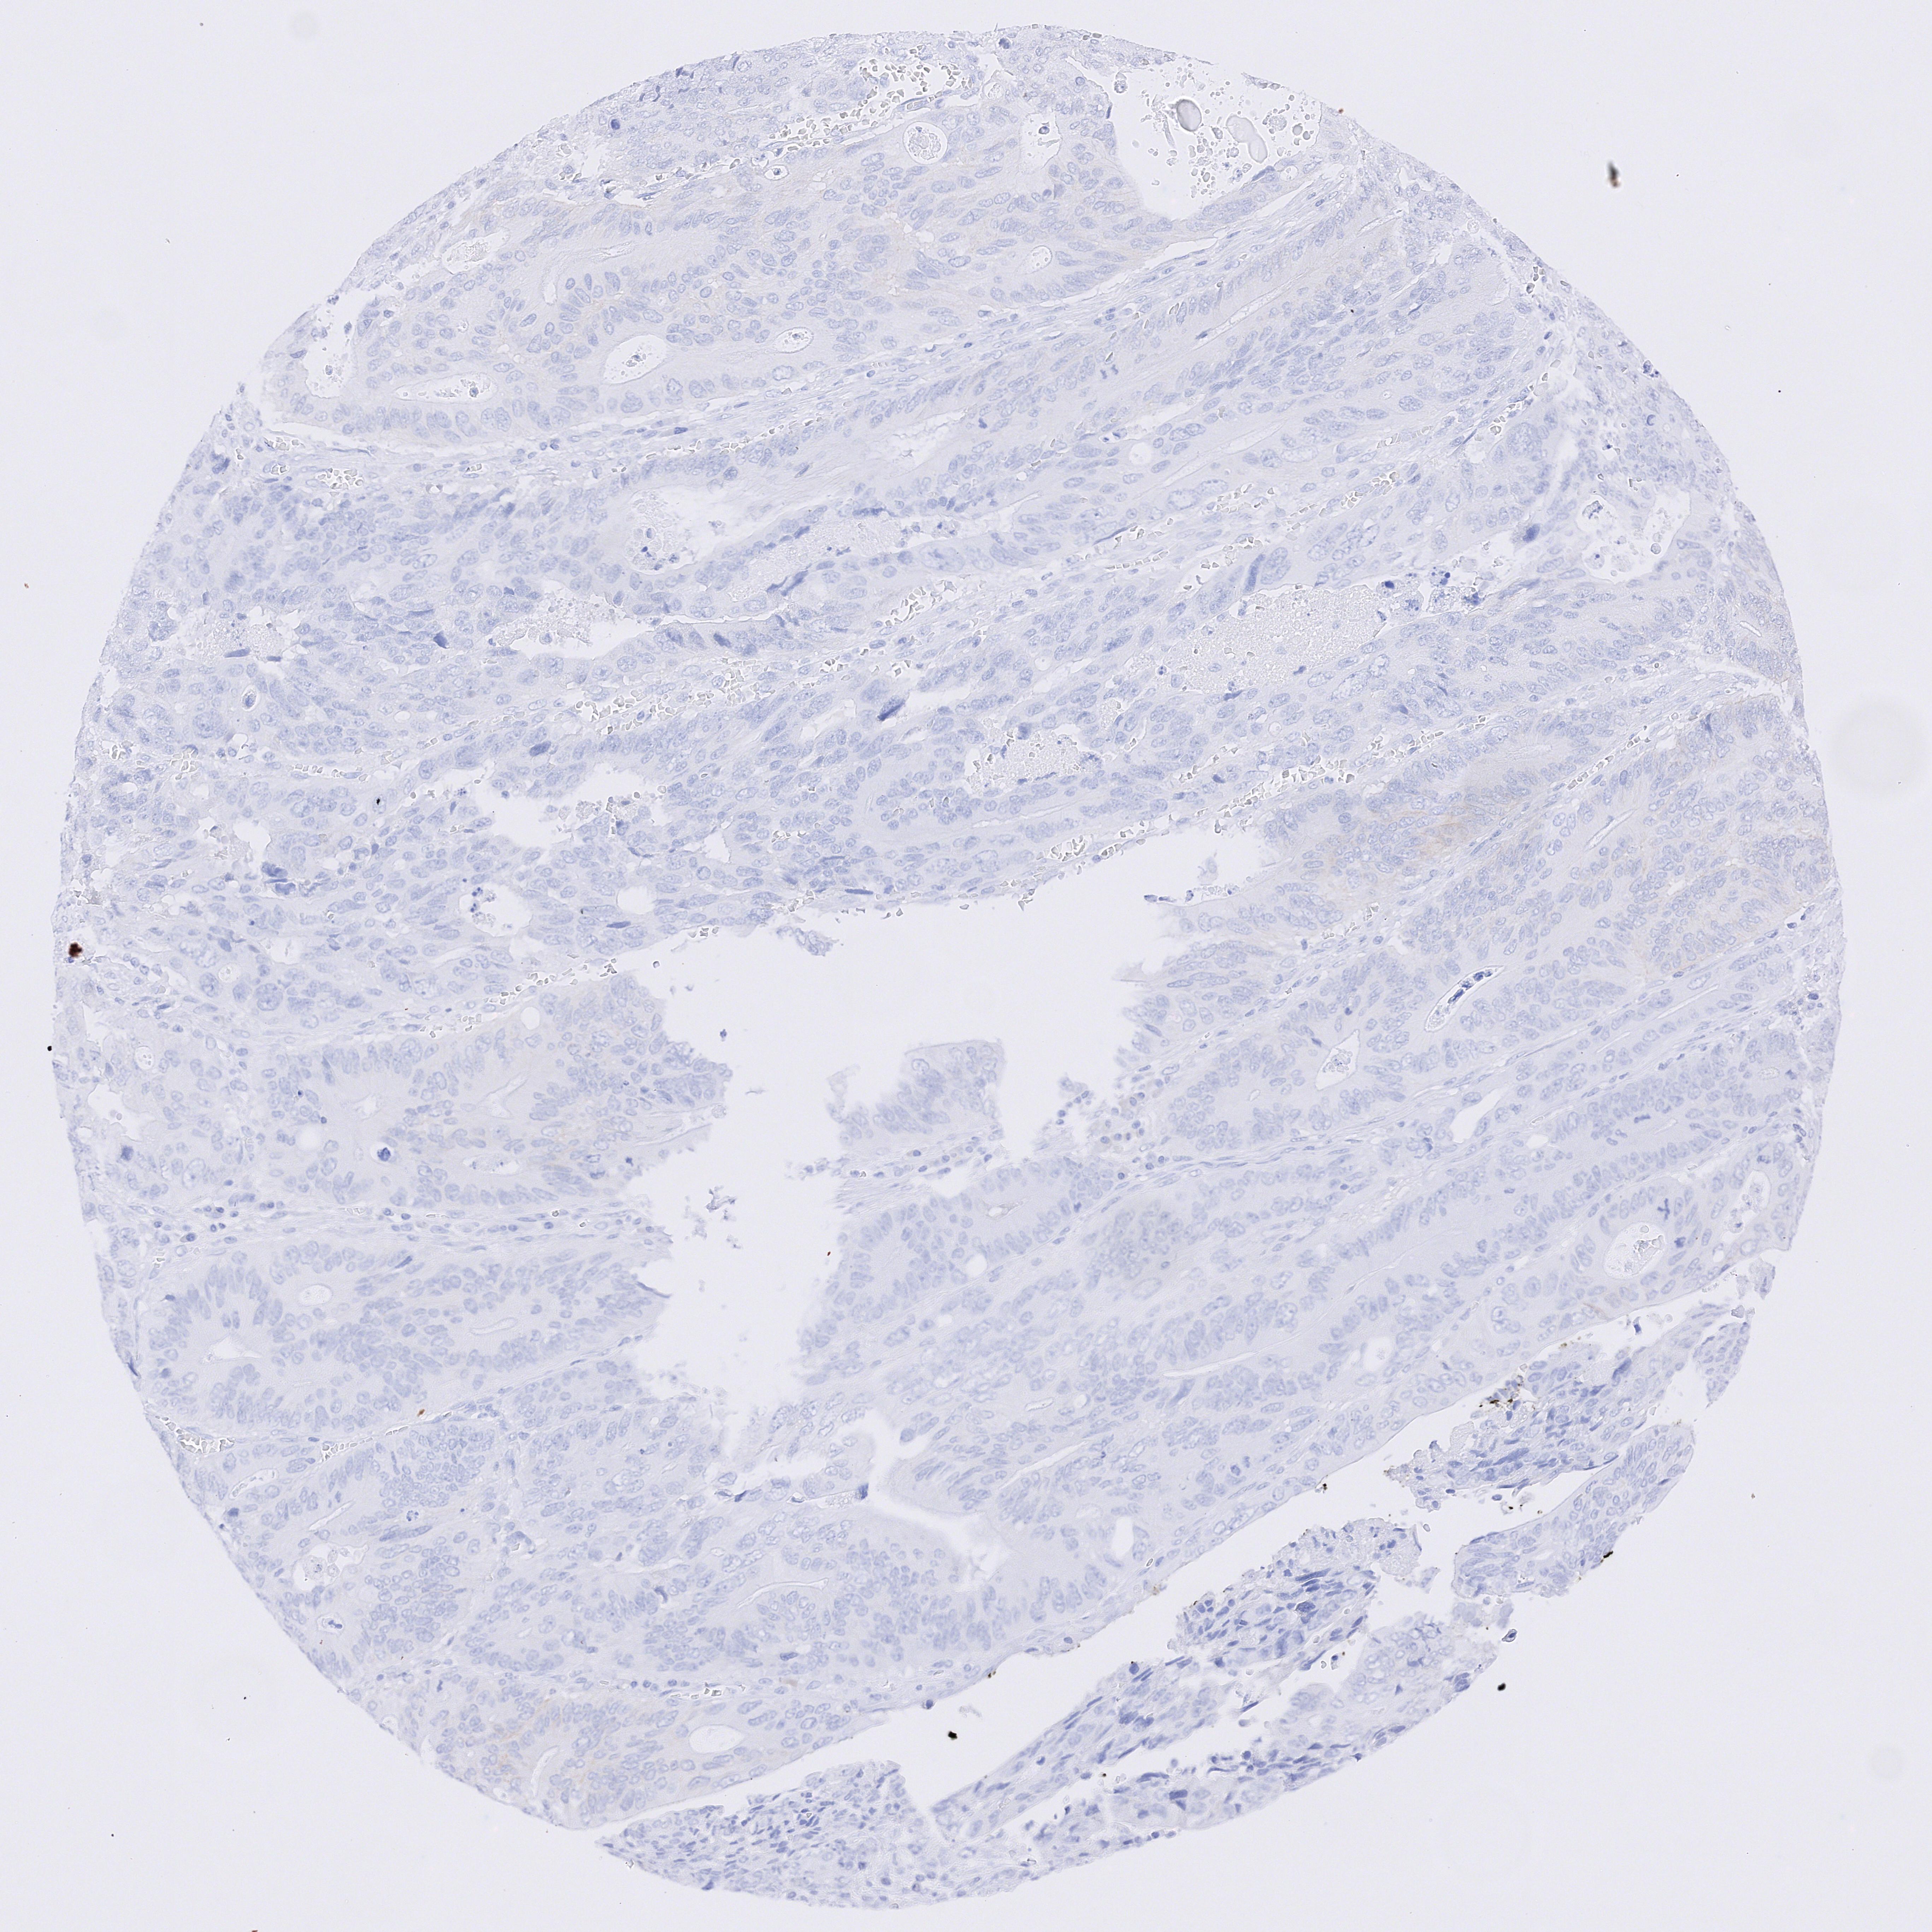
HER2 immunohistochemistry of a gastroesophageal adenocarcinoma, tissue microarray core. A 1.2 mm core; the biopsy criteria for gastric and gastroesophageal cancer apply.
Negative for HER2 by immunohistochemistry (score 0).